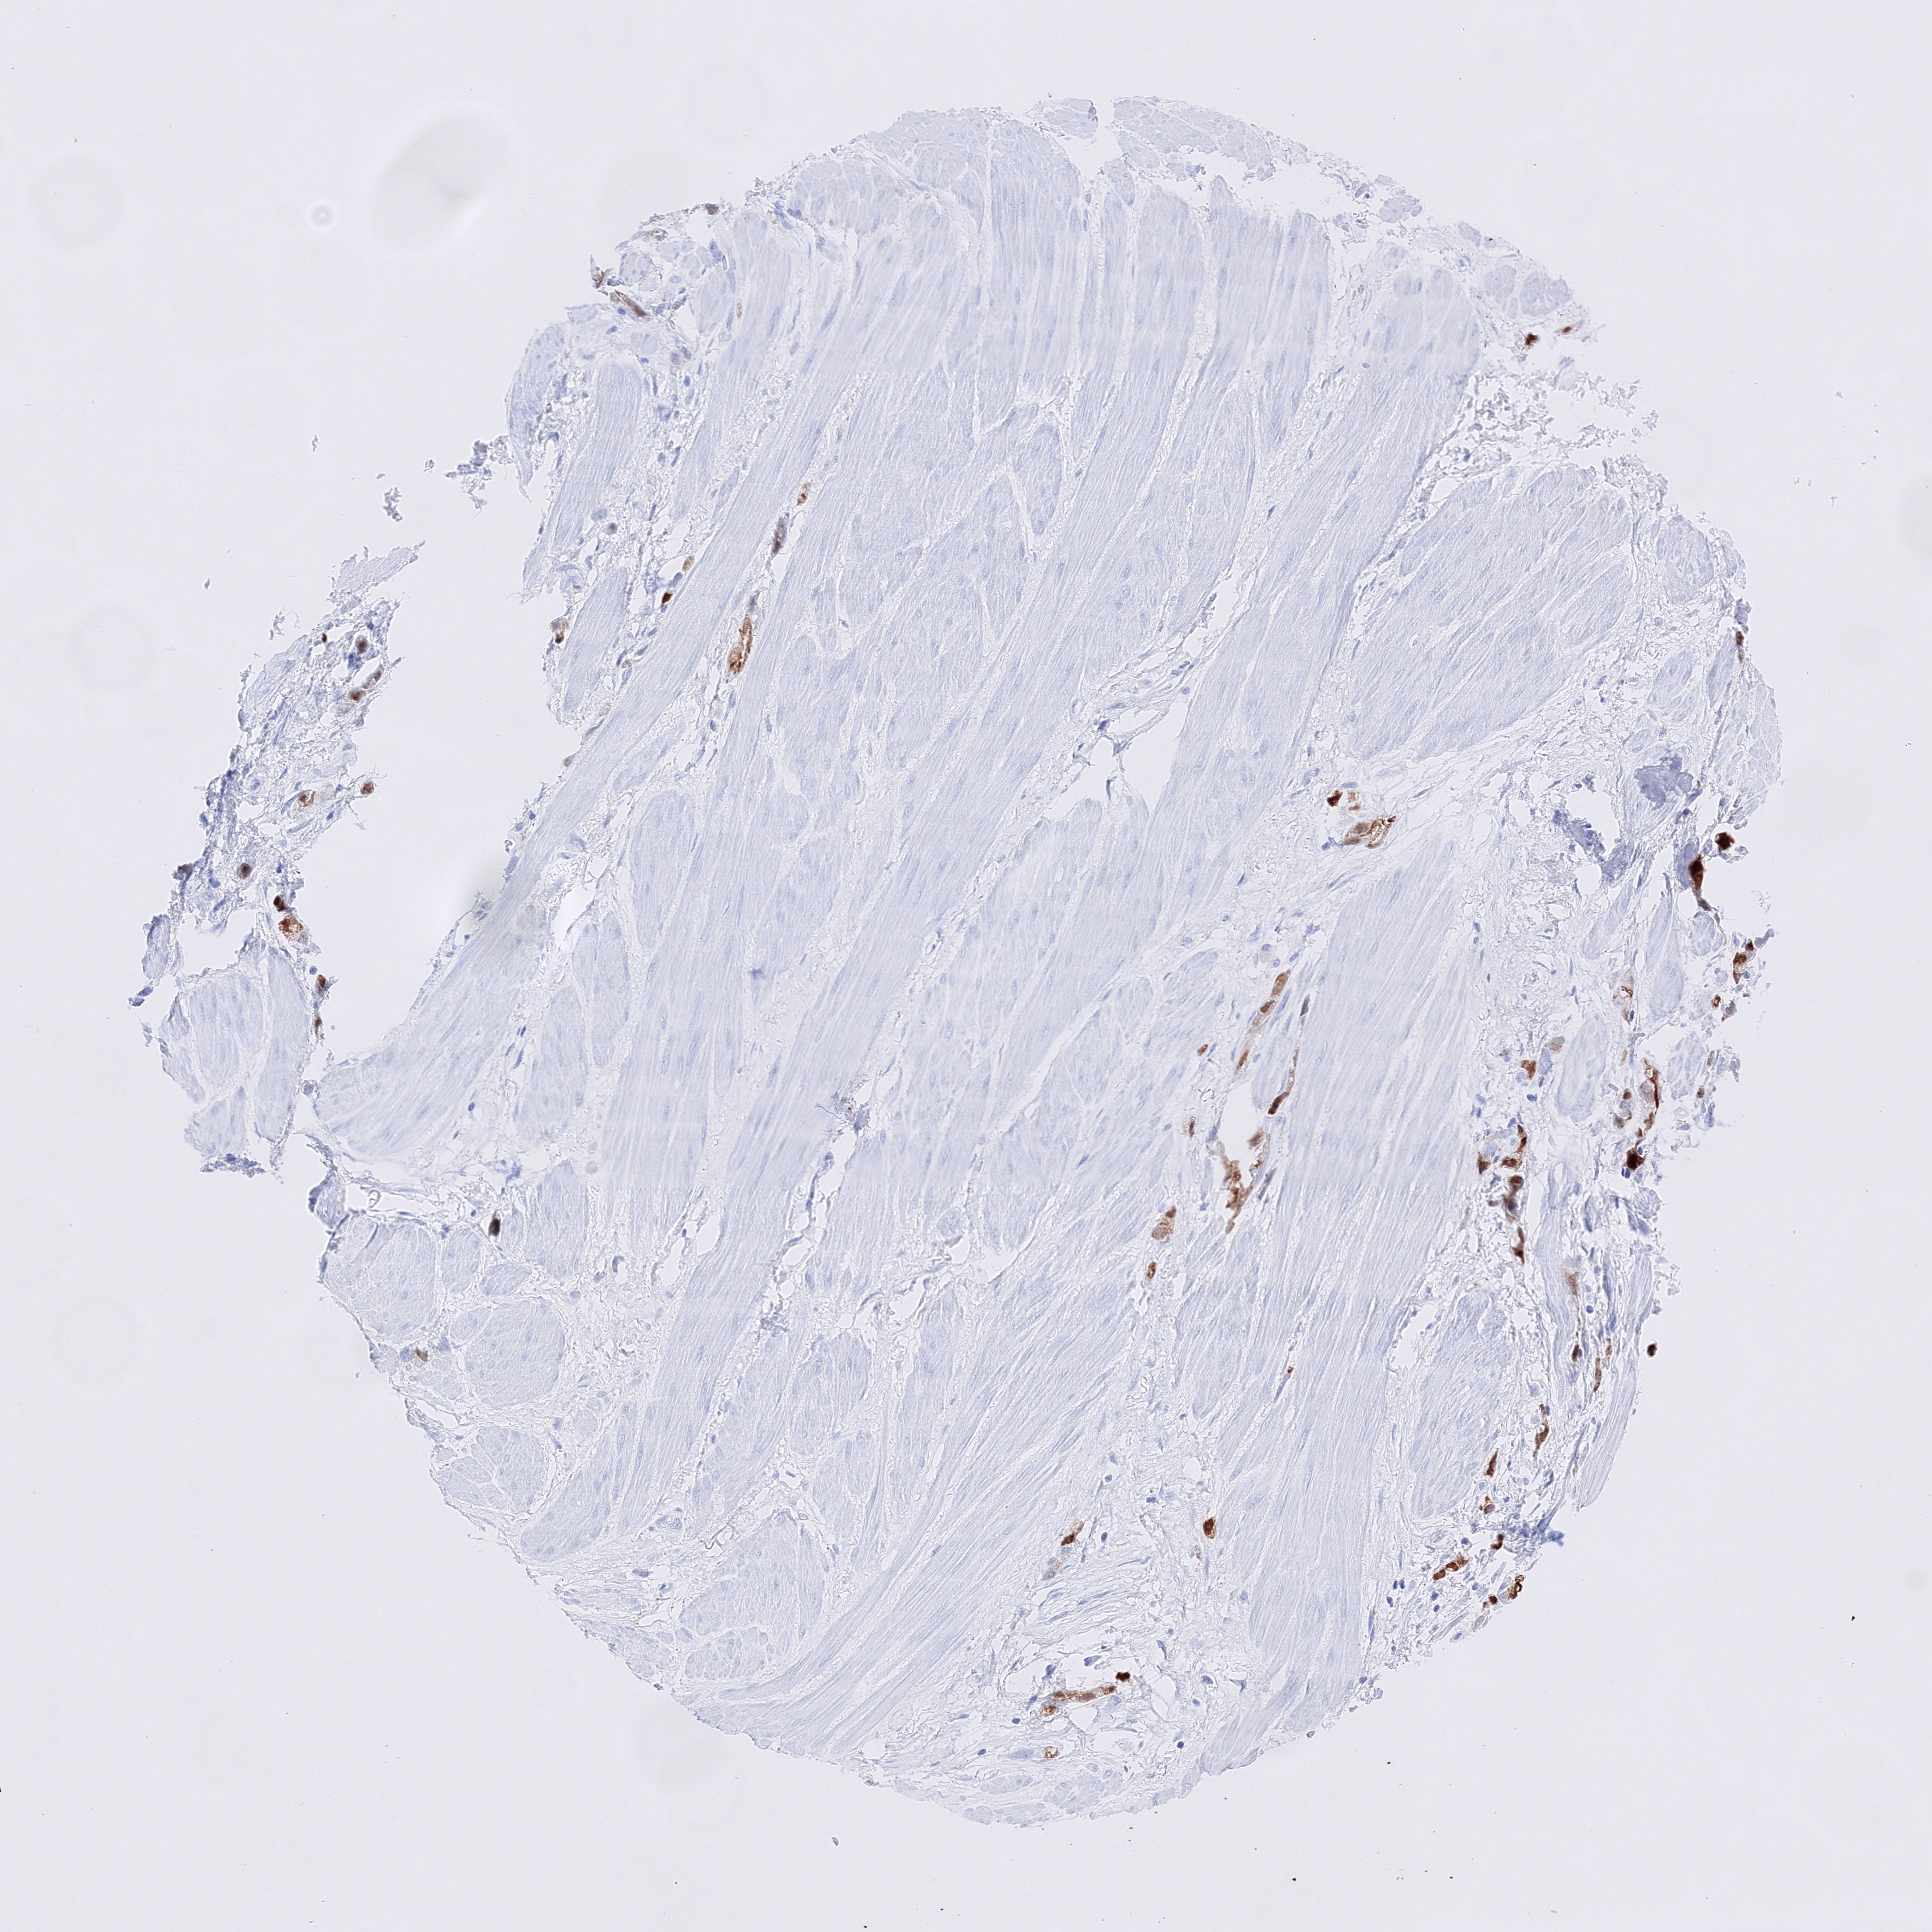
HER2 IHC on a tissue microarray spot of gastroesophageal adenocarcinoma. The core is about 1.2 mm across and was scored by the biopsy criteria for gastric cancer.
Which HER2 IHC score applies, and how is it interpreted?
Score 1+, which is negative.